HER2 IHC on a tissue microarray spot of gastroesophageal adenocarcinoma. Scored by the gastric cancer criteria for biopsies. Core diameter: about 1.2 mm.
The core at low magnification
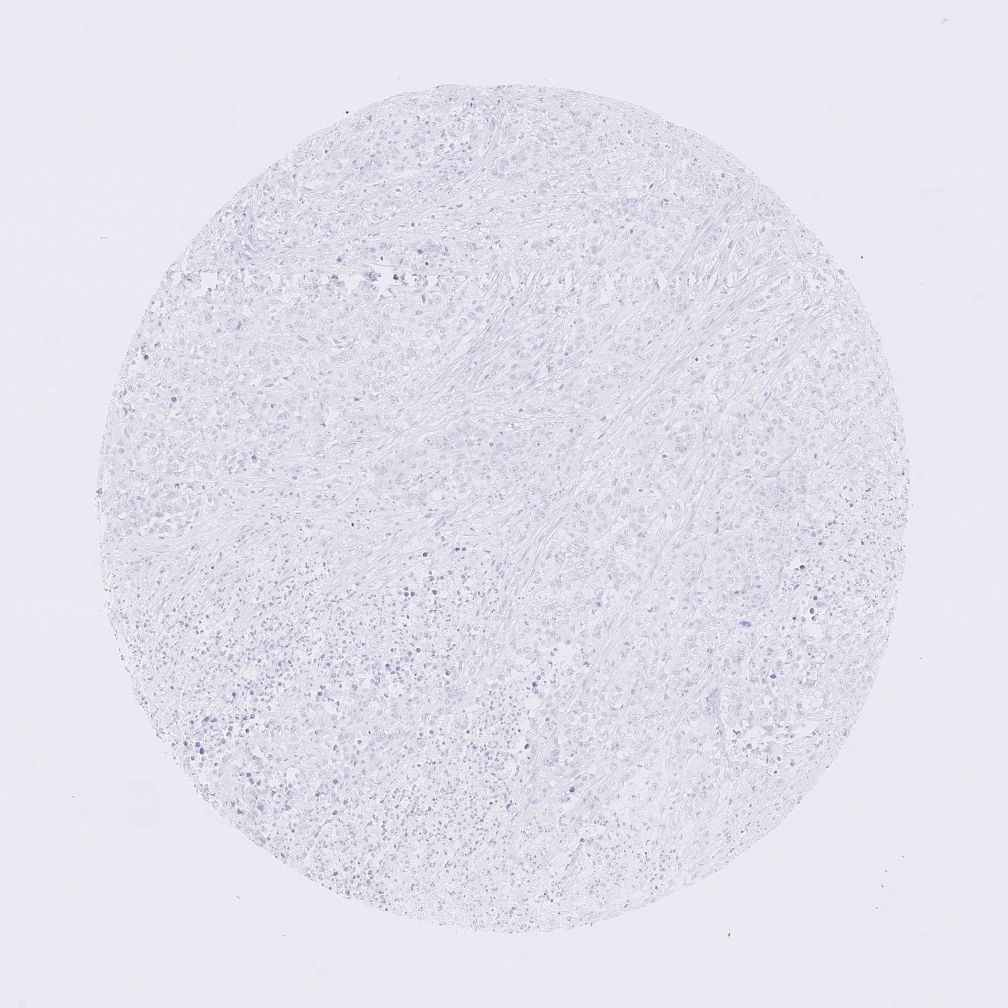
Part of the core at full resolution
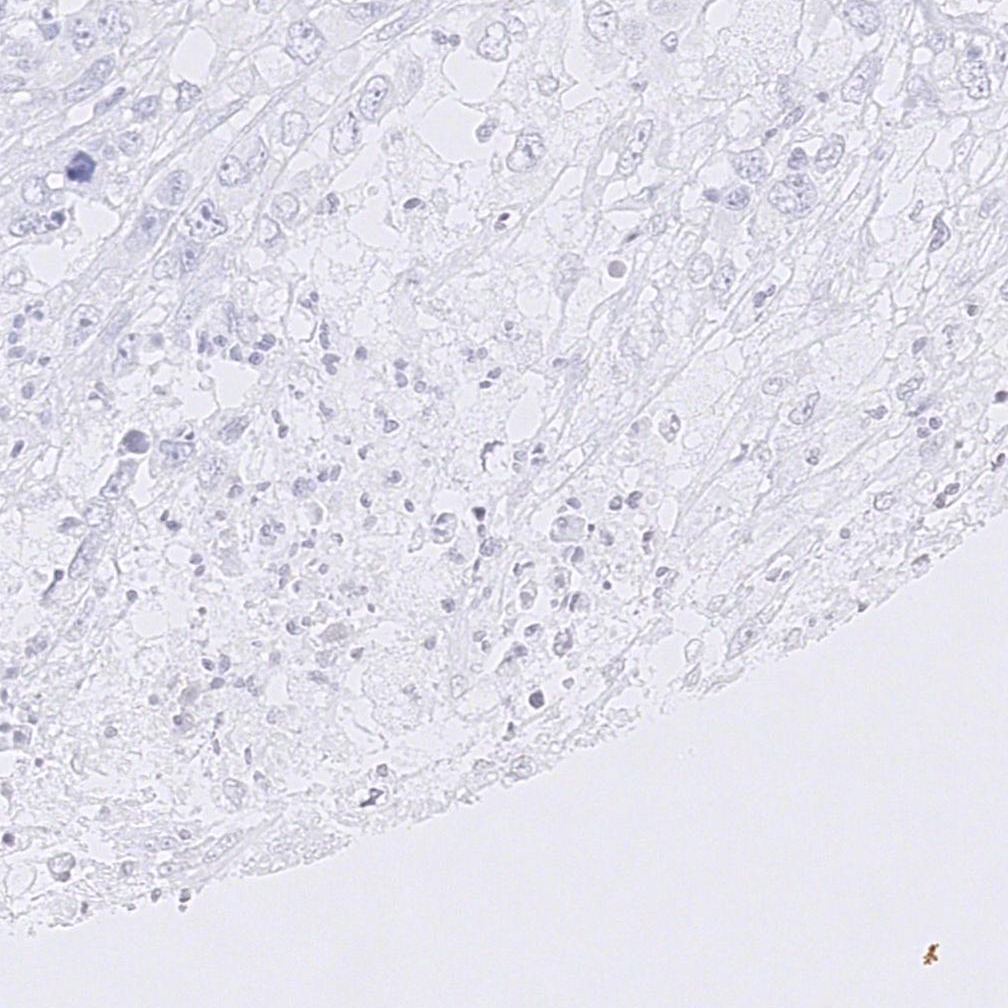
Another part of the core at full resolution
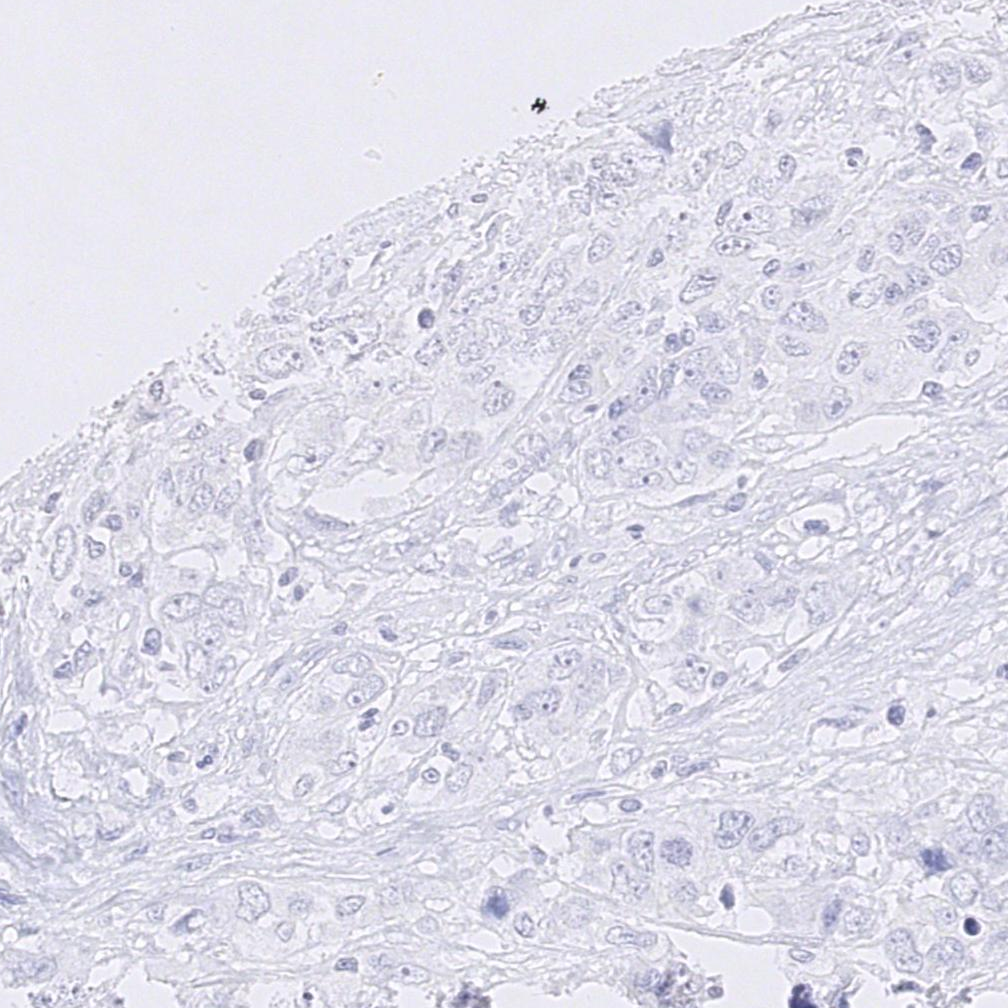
HER2 score 0, defined as no group of 5 or more tumor cells with membrane staining. The result is negative.